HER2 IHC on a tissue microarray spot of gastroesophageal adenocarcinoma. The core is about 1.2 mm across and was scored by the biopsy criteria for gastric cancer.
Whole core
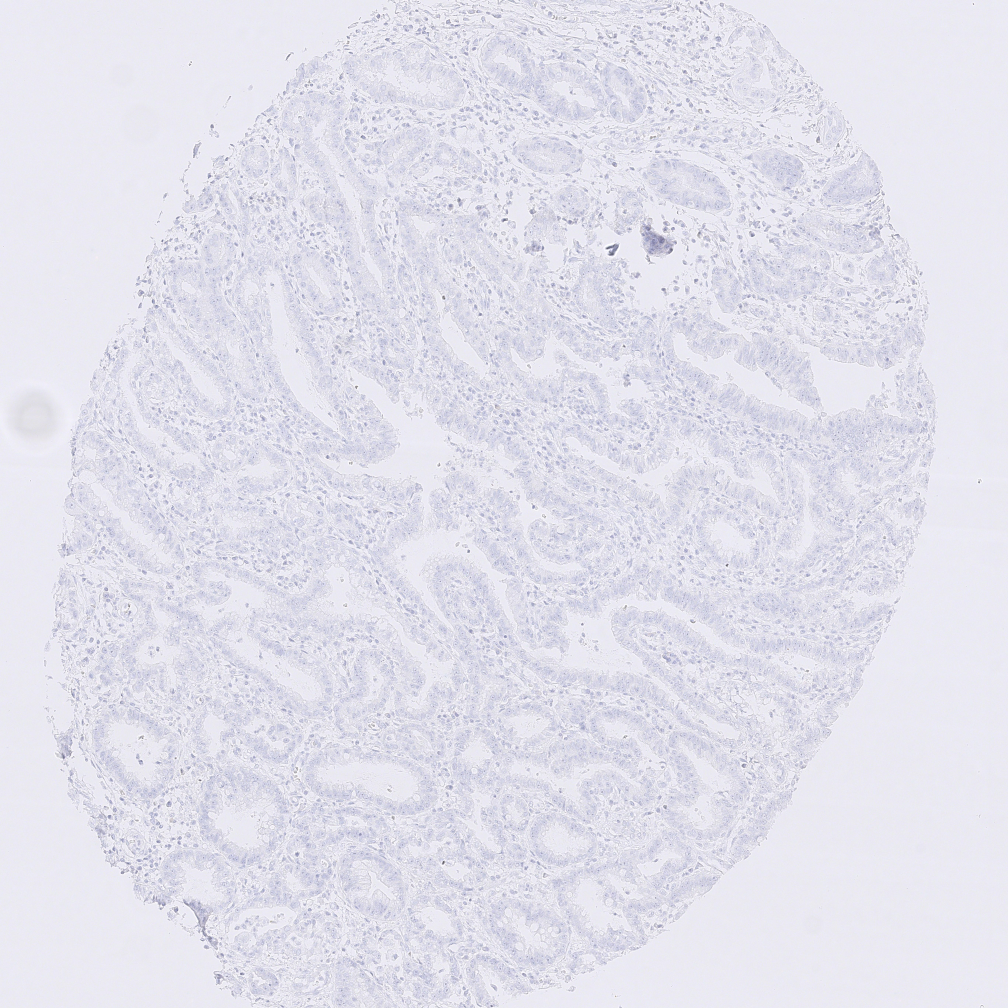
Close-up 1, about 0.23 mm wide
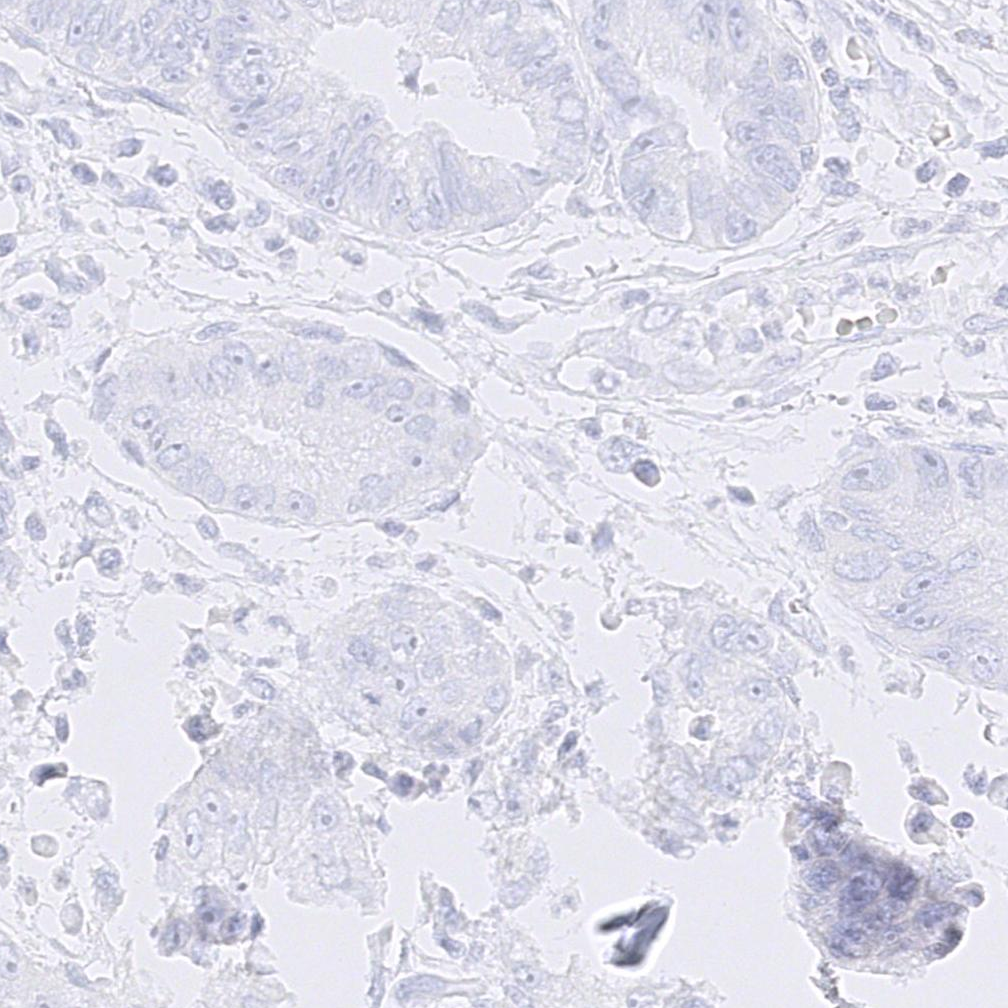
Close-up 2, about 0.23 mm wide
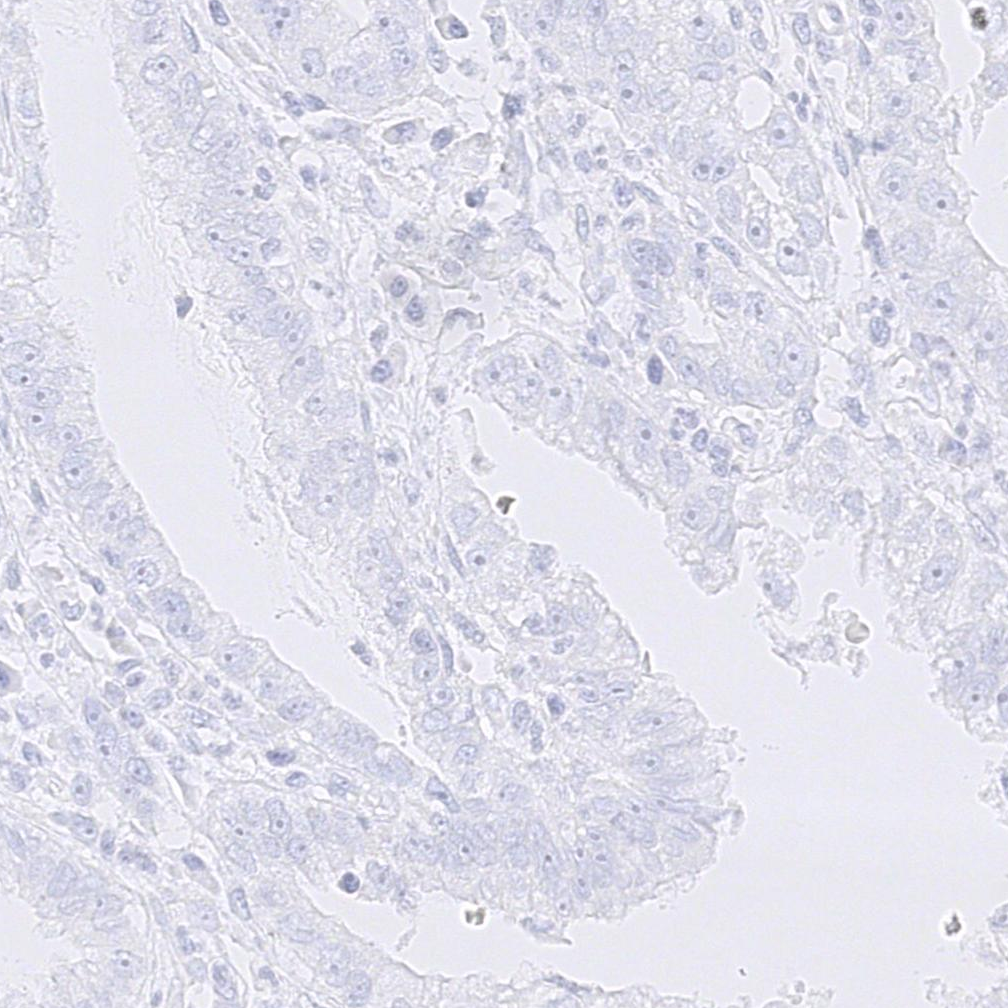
Score 0, which is negative.